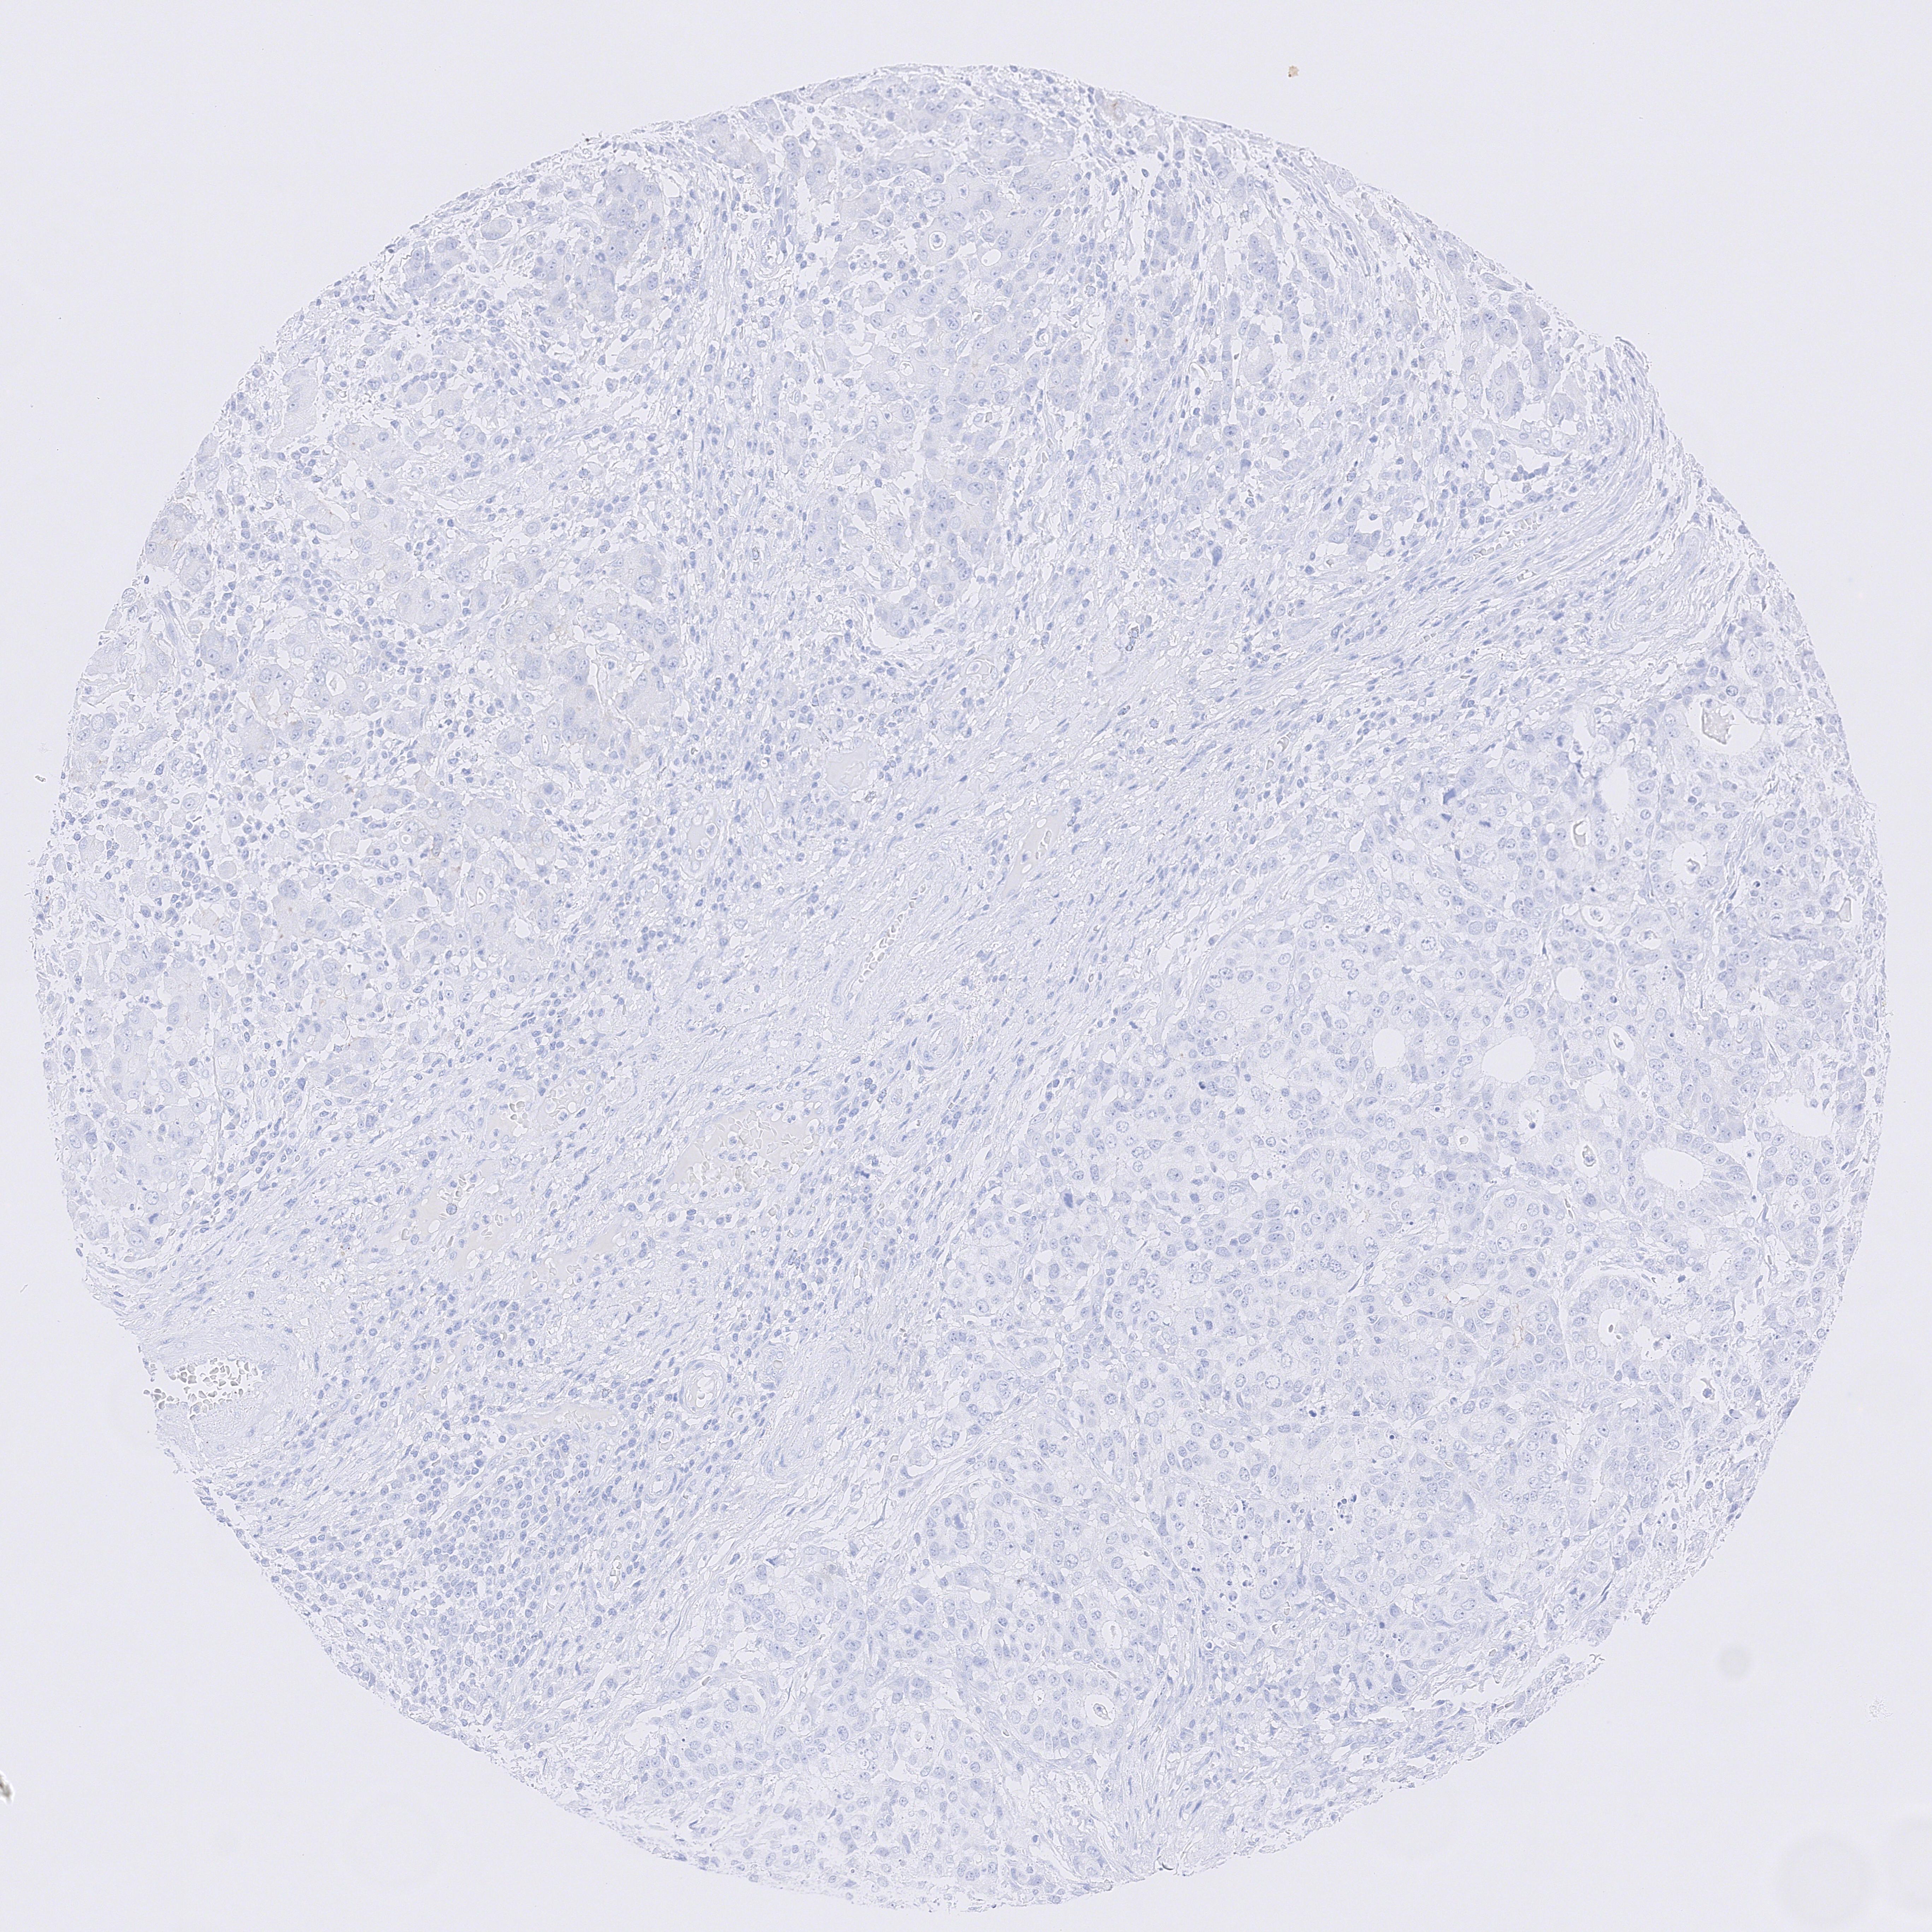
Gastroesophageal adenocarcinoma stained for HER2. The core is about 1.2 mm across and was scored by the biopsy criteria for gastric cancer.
IHC score: 1+
Interpretation: negative